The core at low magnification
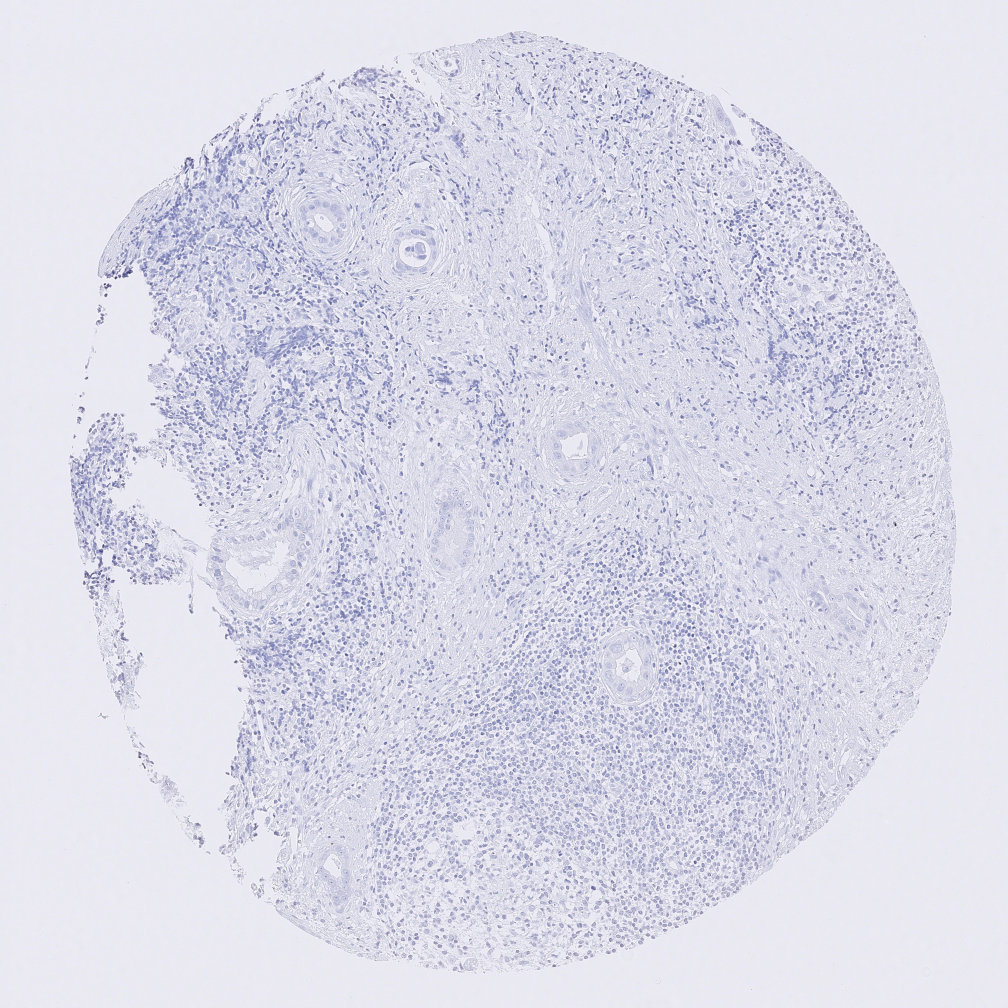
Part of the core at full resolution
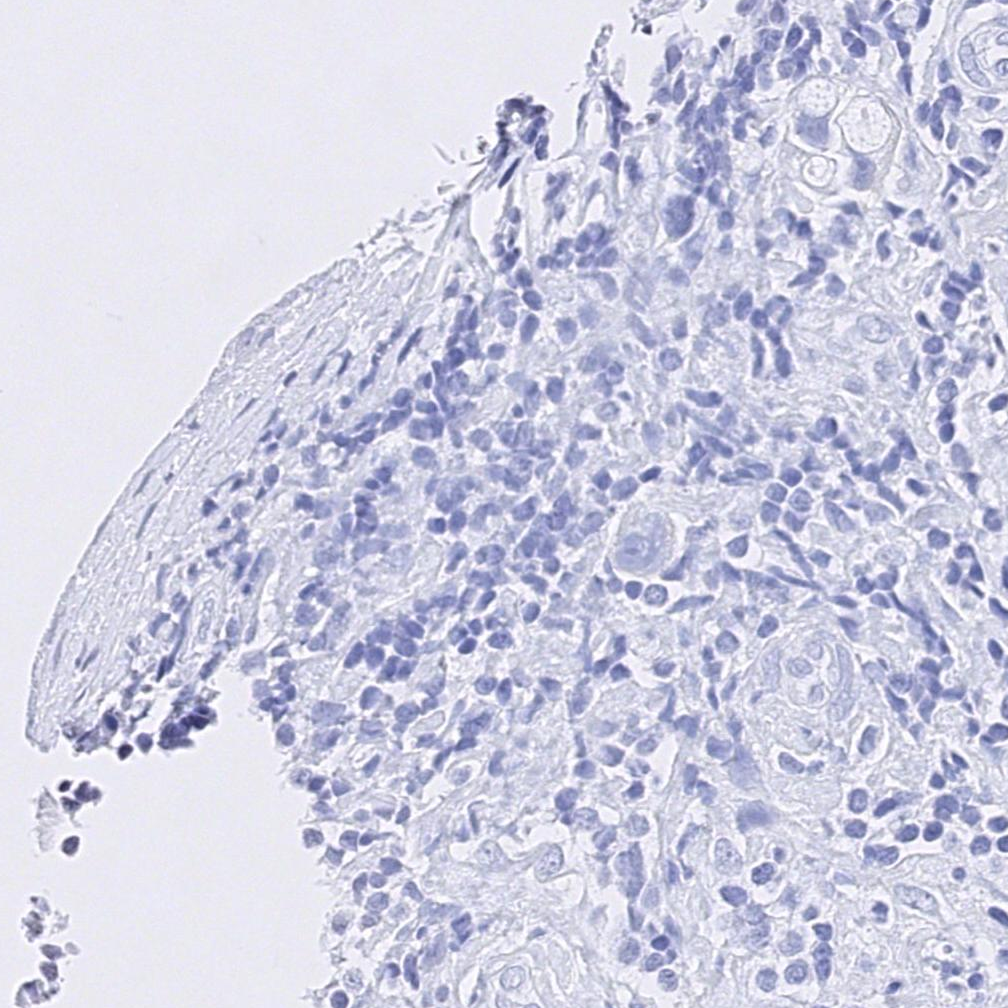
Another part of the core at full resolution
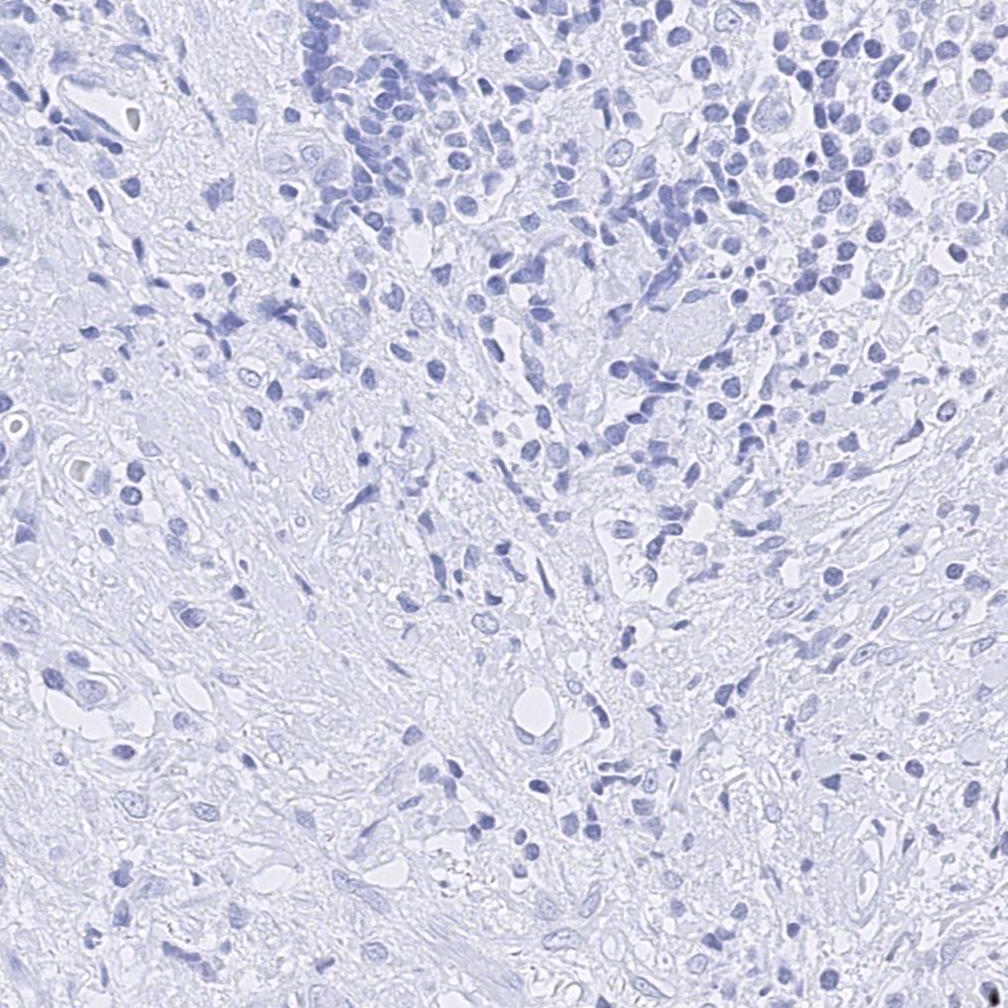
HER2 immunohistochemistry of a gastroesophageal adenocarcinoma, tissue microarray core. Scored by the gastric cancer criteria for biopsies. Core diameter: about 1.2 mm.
IHC score: 0
Interpretation: negative